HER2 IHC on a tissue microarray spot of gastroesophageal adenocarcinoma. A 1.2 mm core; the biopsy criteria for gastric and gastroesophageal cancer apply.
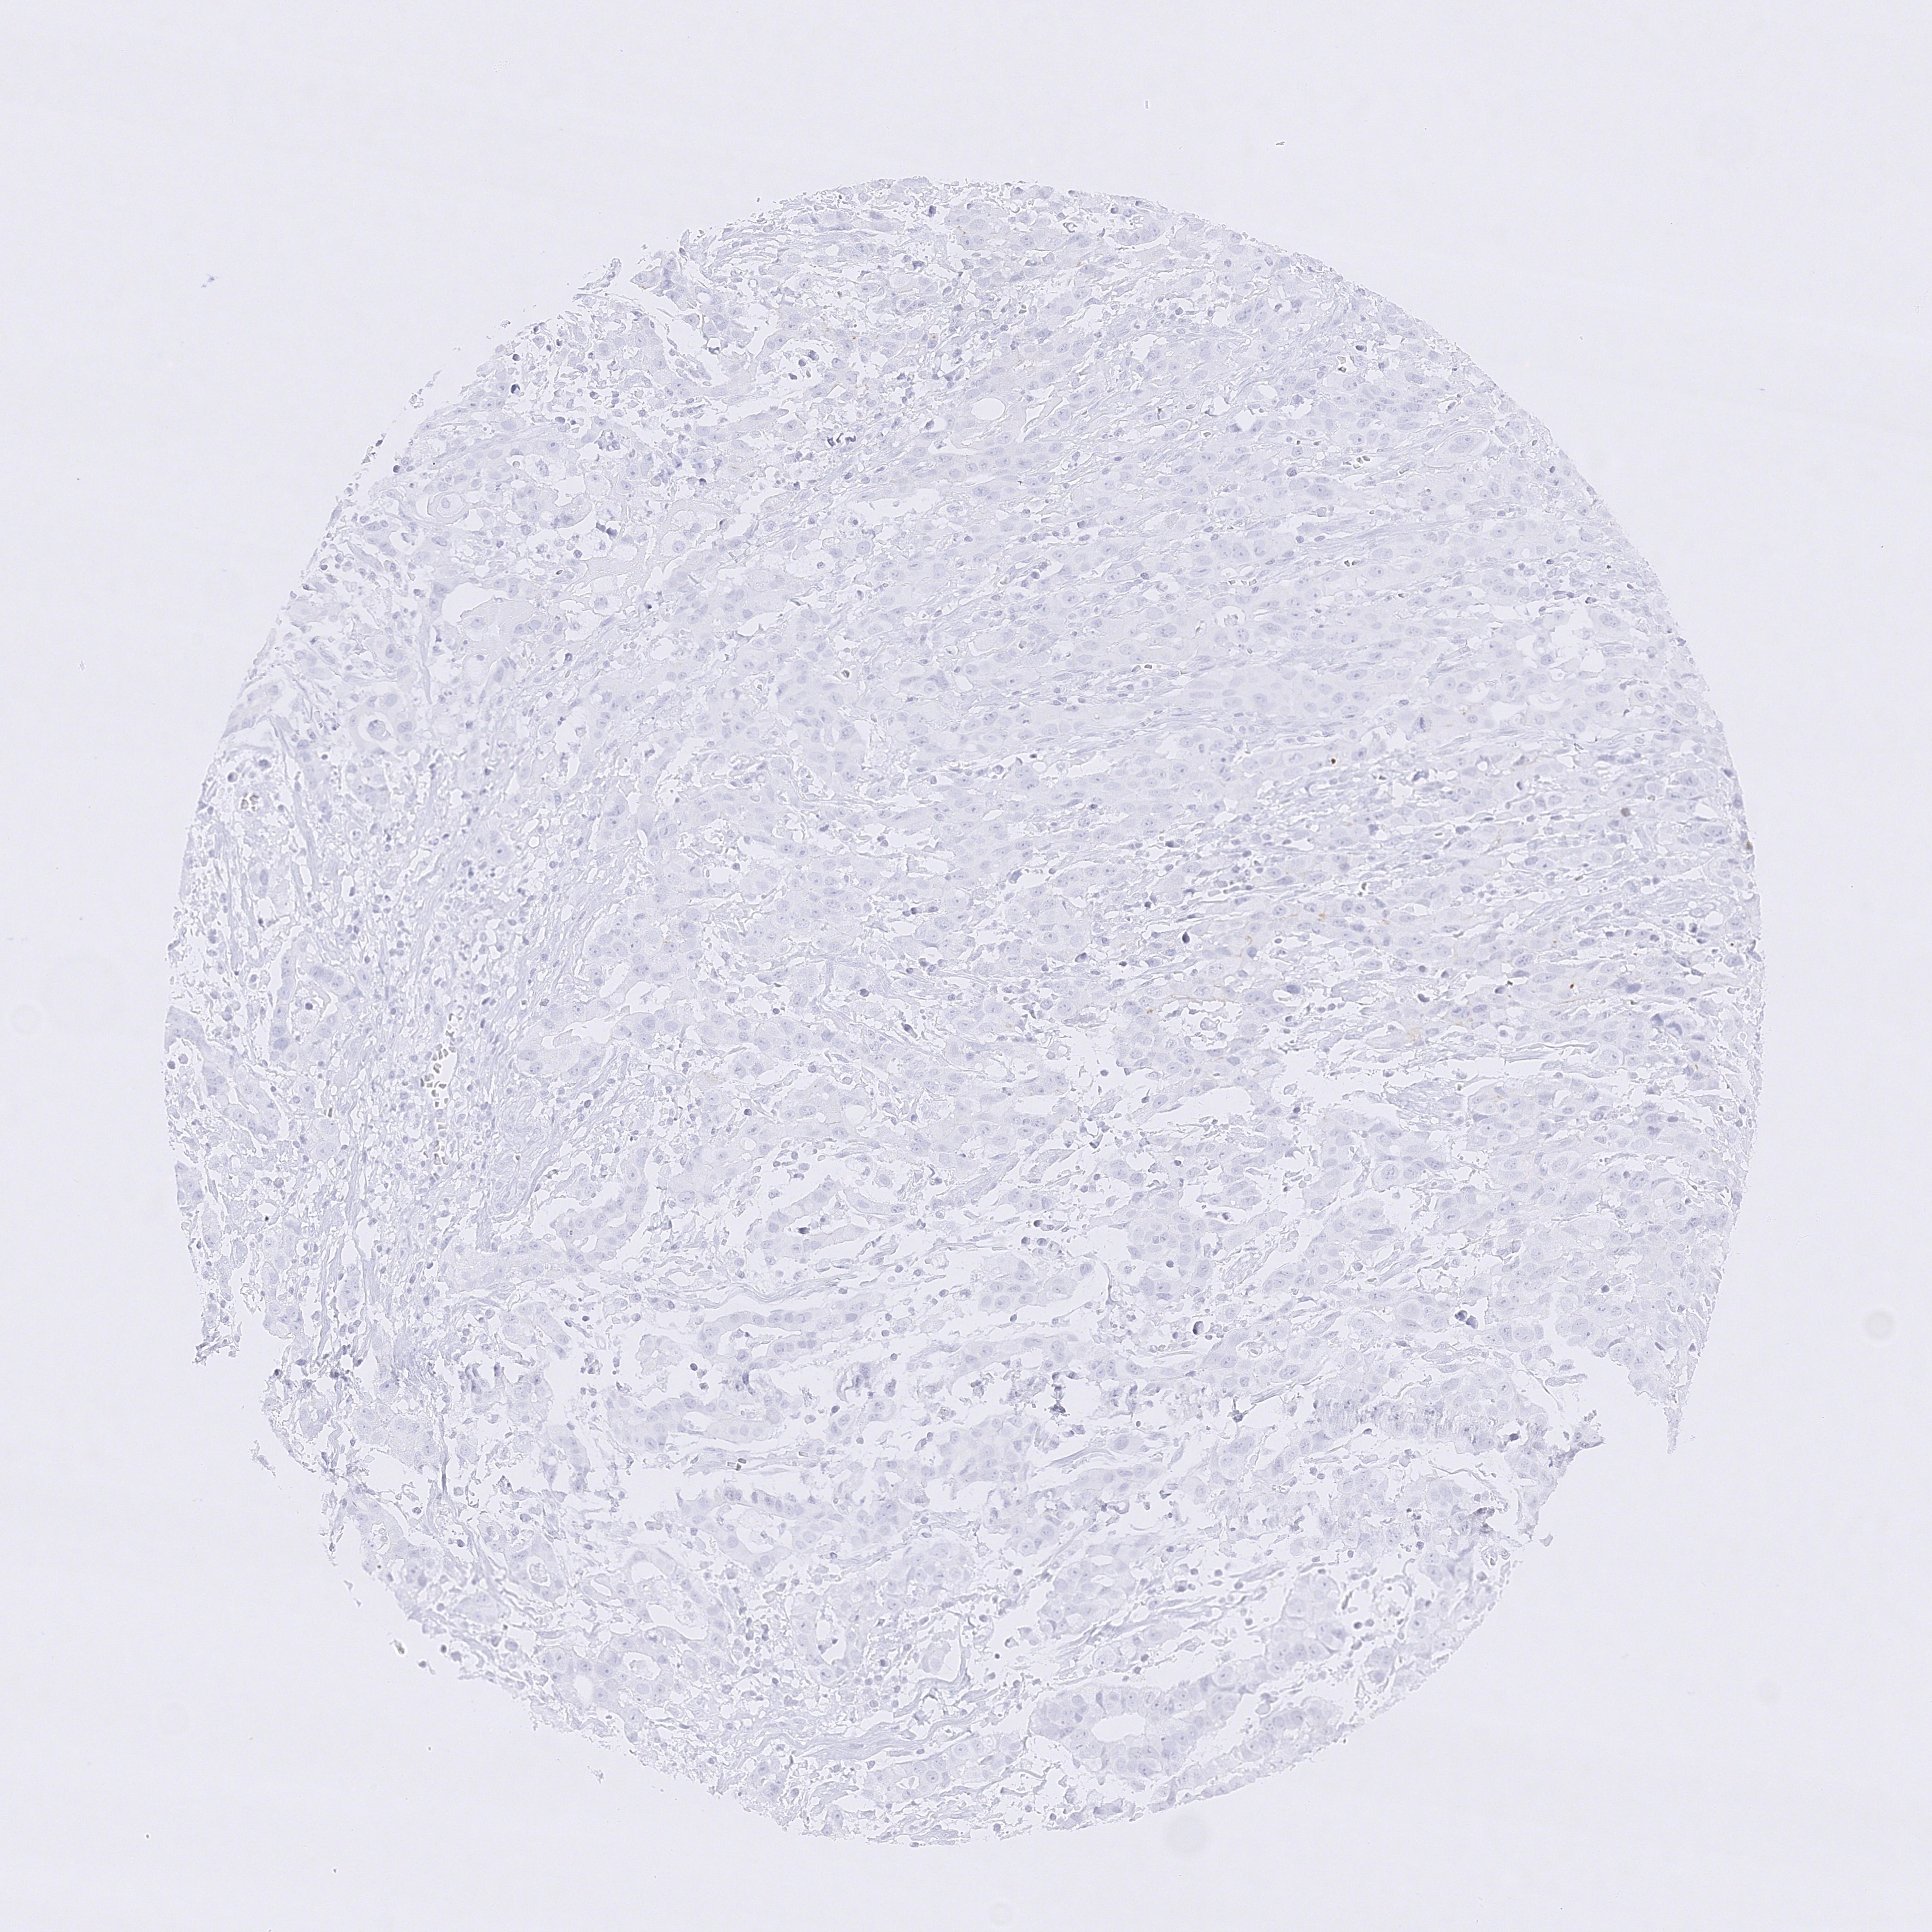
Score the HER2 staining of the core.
HER2 IHC score 0, defined as no group of 5 or more tumor cells with membrane staining. The result is negative.